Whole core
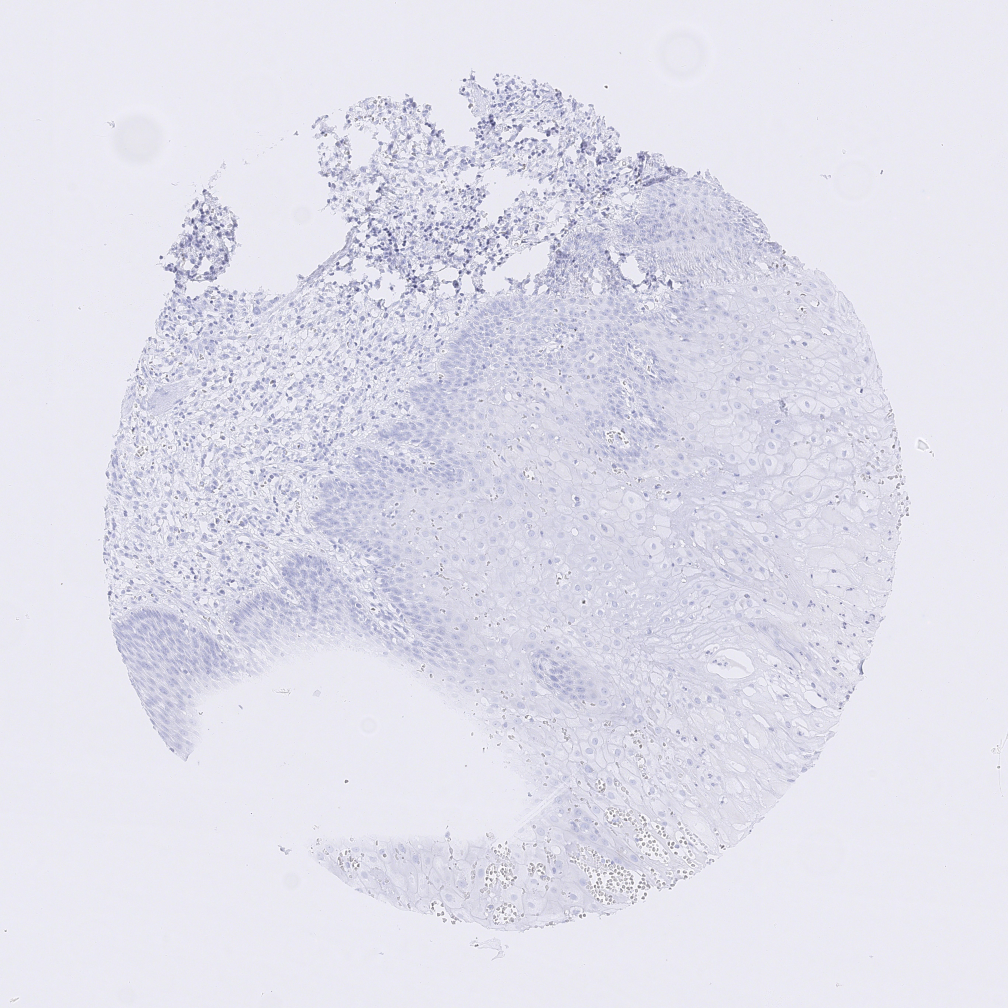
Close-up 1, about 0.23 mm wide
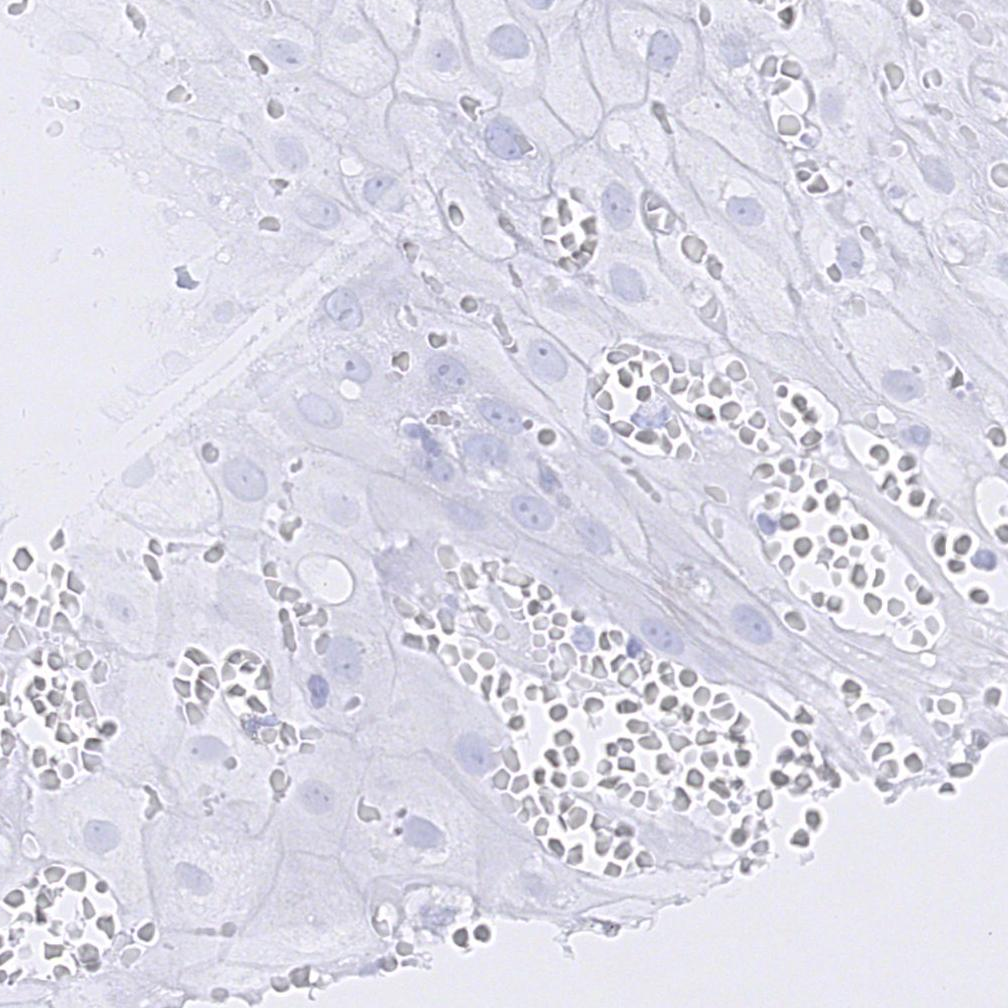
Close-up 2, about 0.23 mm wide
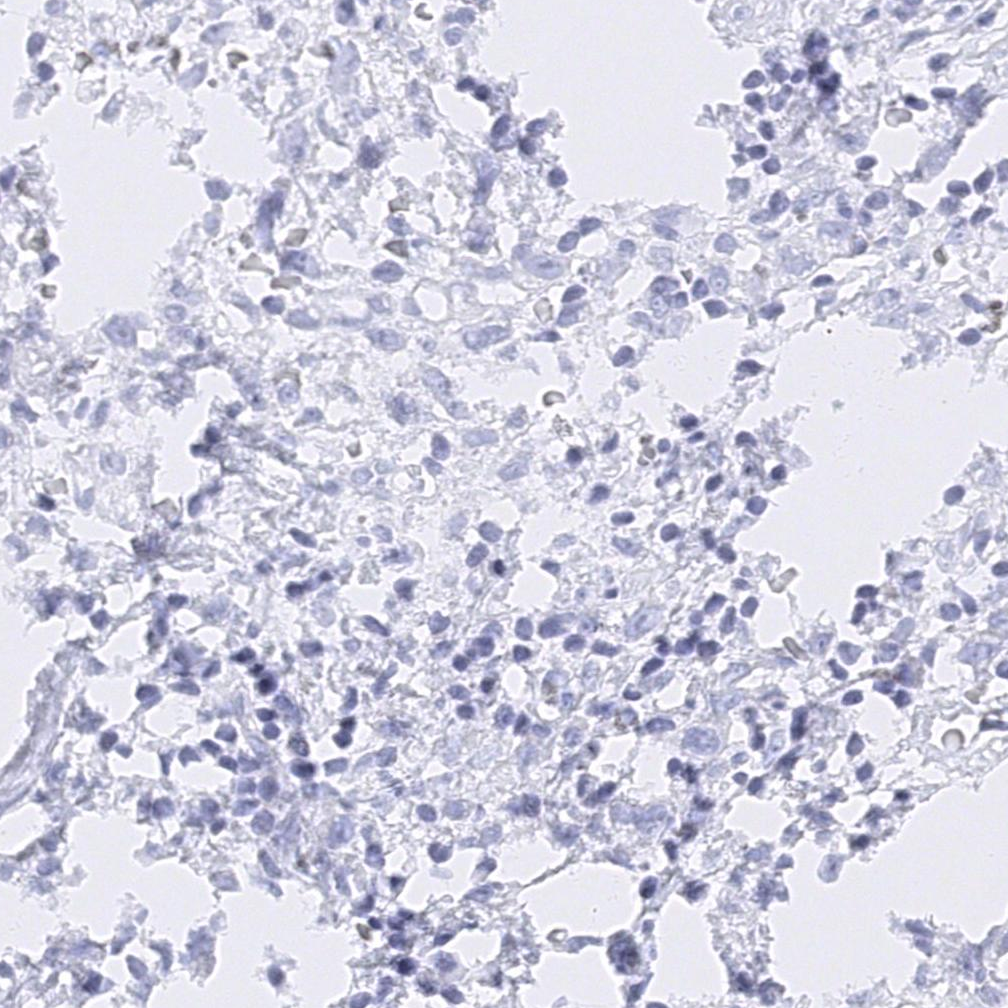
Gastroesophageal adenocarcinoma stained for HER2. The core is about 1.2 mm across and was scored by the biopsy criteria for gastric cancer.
Negative for HER2 by immunohistochemistry (score 0).